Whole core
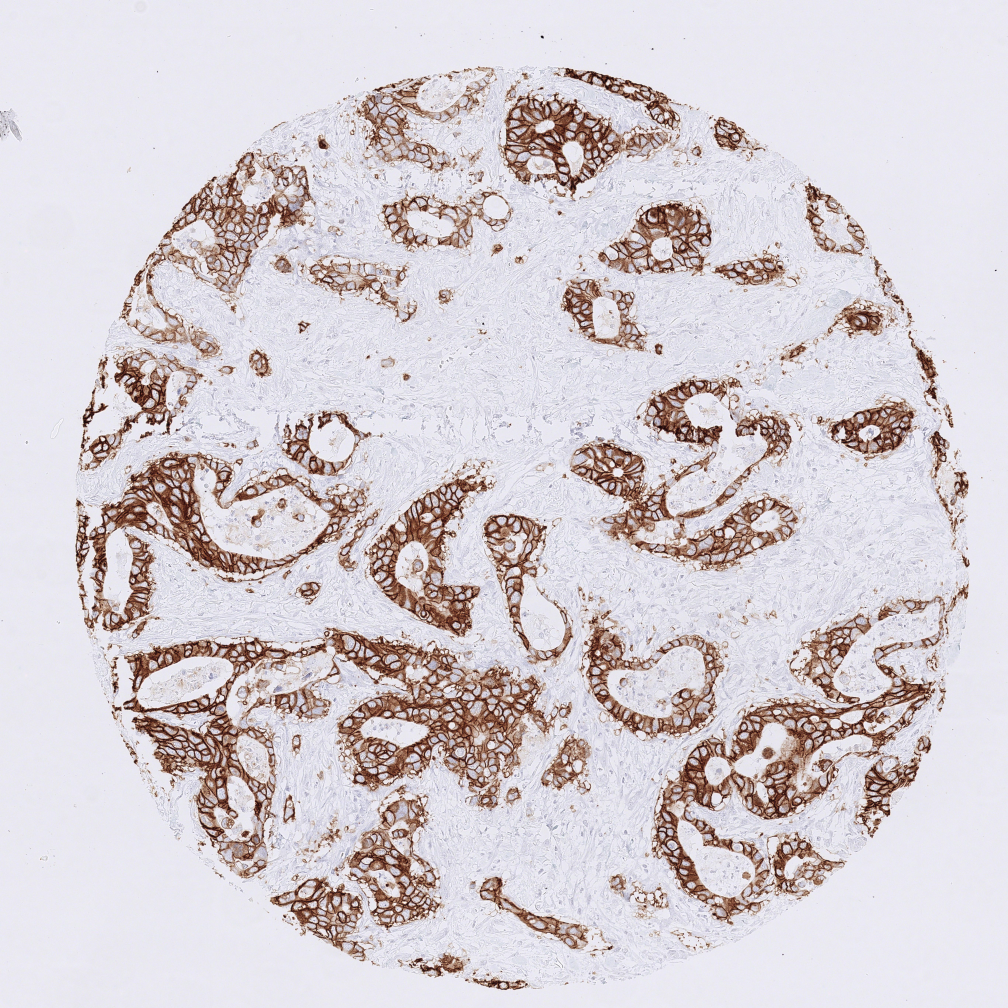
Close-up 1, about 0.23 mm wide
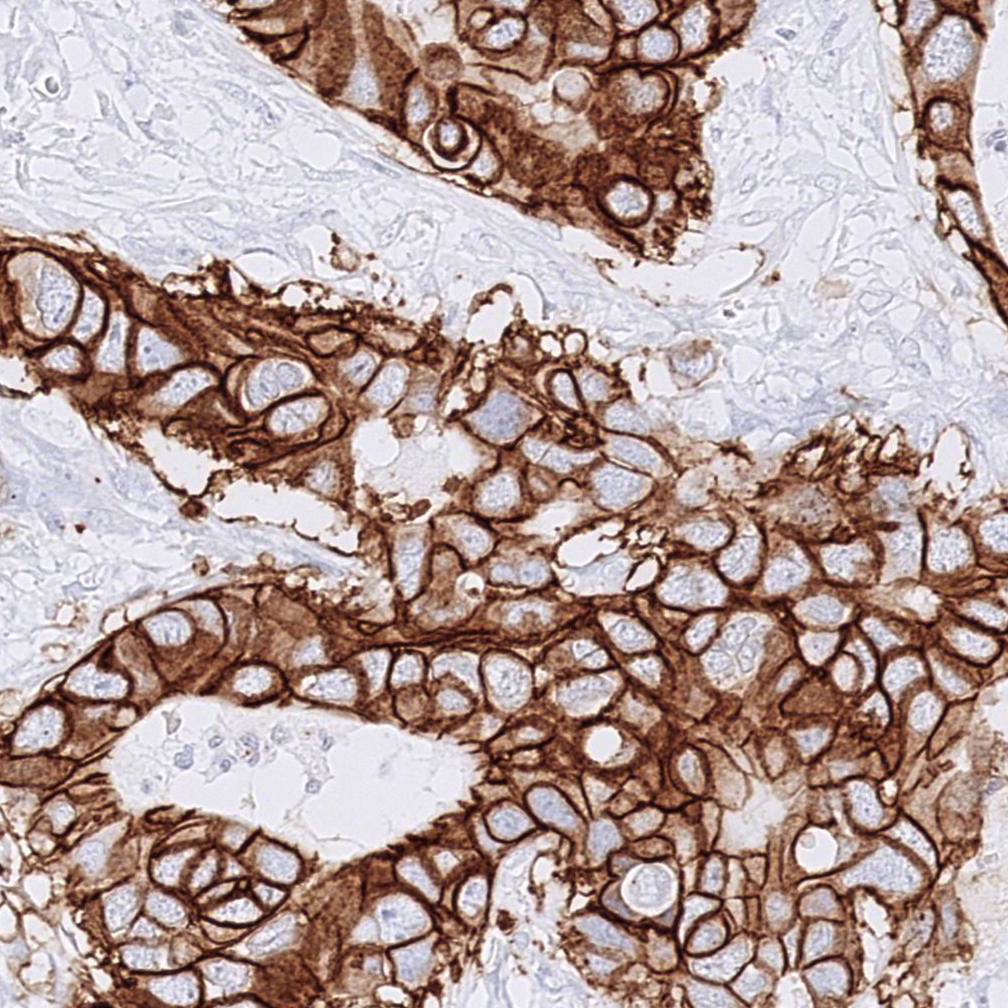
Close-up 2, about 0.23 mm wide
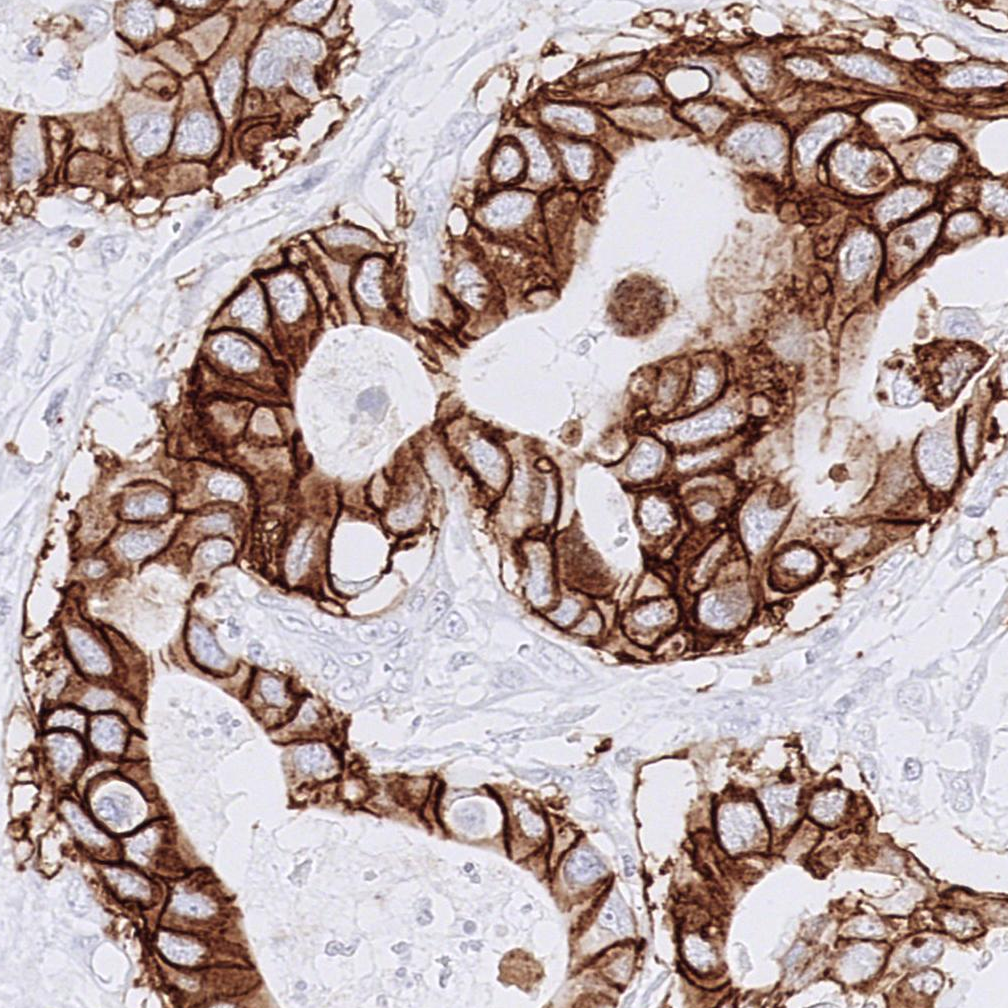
Tissue core of gastroesophageal adenocarcinoma, HER2 immunostain.
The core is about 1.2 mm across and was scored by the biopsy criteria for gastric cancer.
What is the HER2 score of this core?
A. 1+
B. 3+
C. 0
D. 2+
B. 3+